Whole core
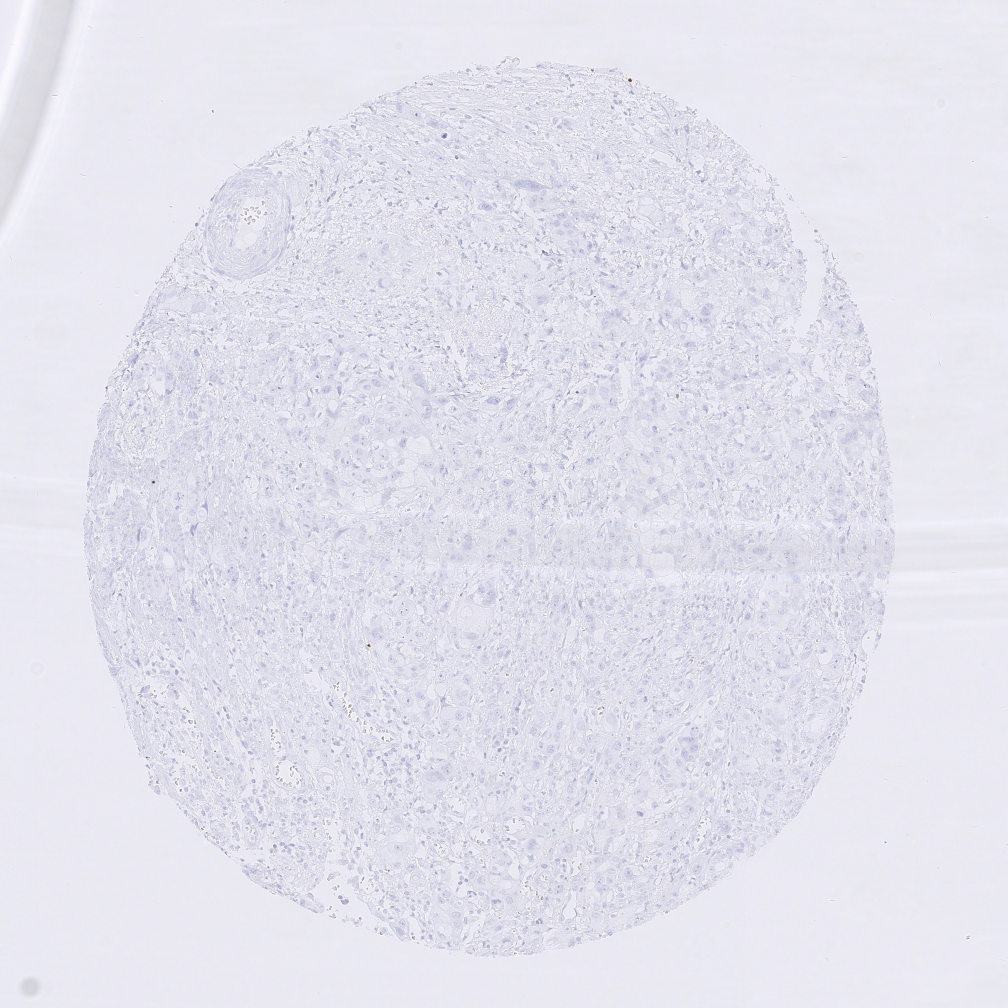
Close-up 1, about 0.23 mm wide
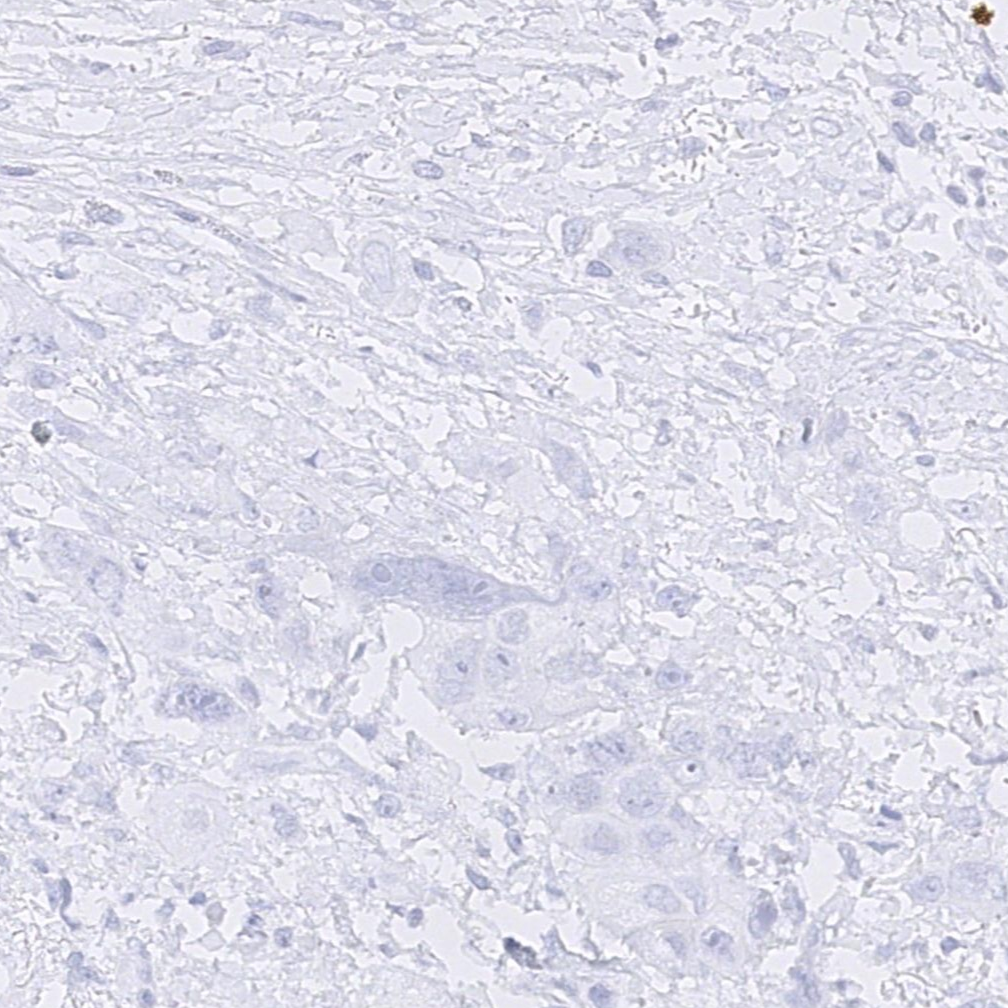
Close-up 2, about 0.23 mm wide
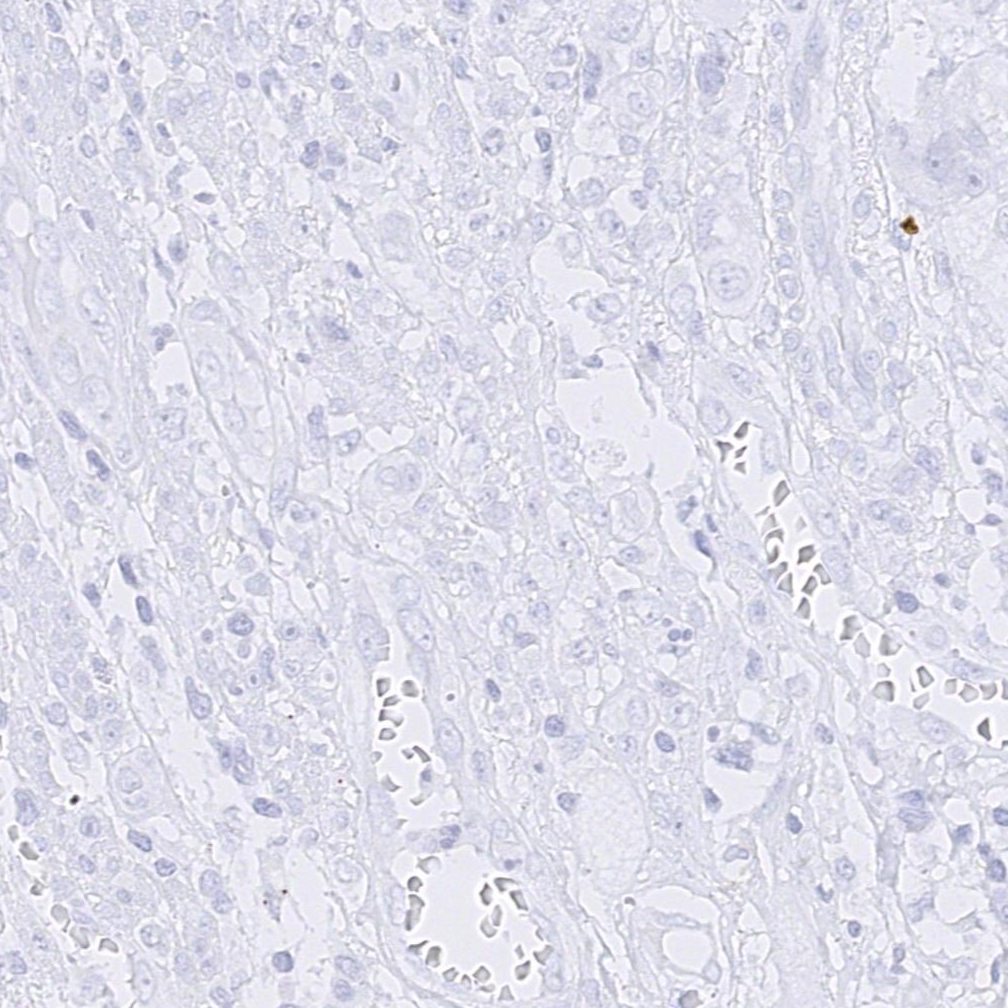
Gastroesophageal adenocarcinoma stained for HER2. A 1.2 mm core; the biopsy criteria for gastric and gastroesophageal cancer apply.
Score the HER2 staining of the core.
HER2 IHC score 0, defined as no group of 5 or more tumor cells with membrane staining. The result is negative.